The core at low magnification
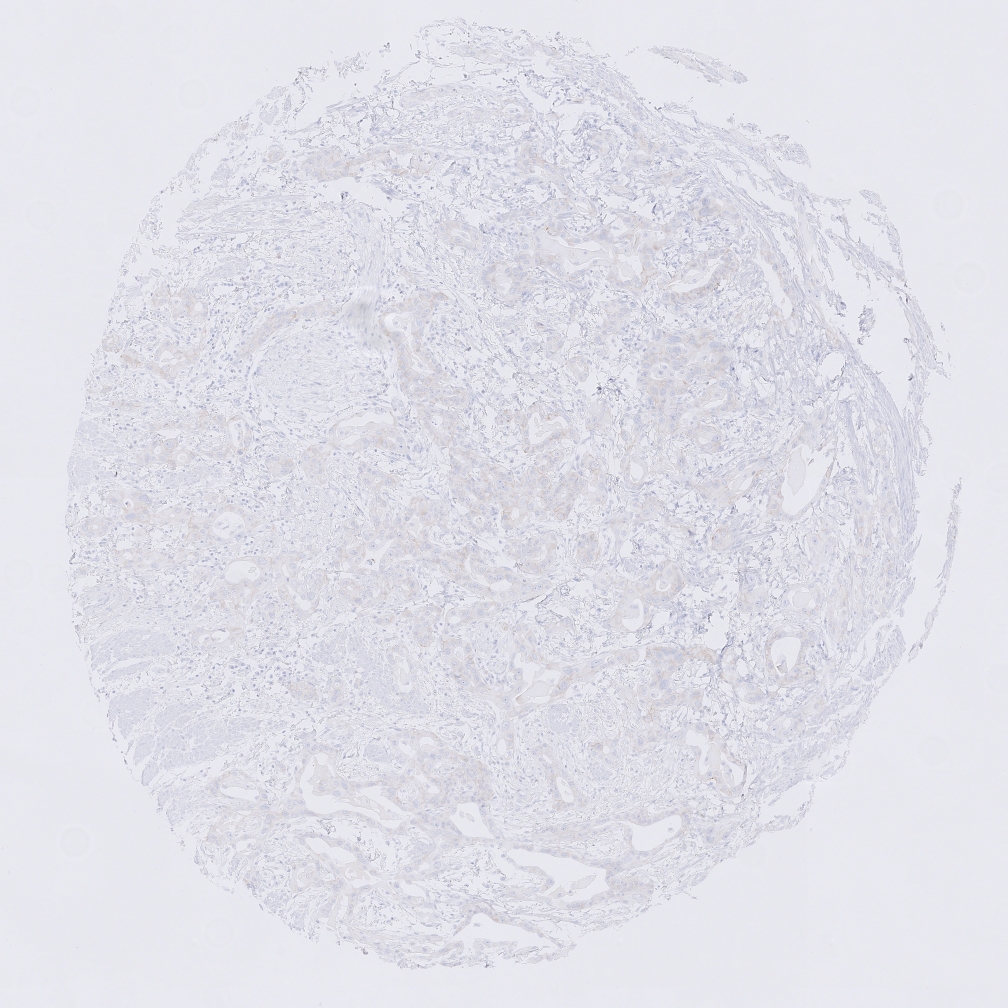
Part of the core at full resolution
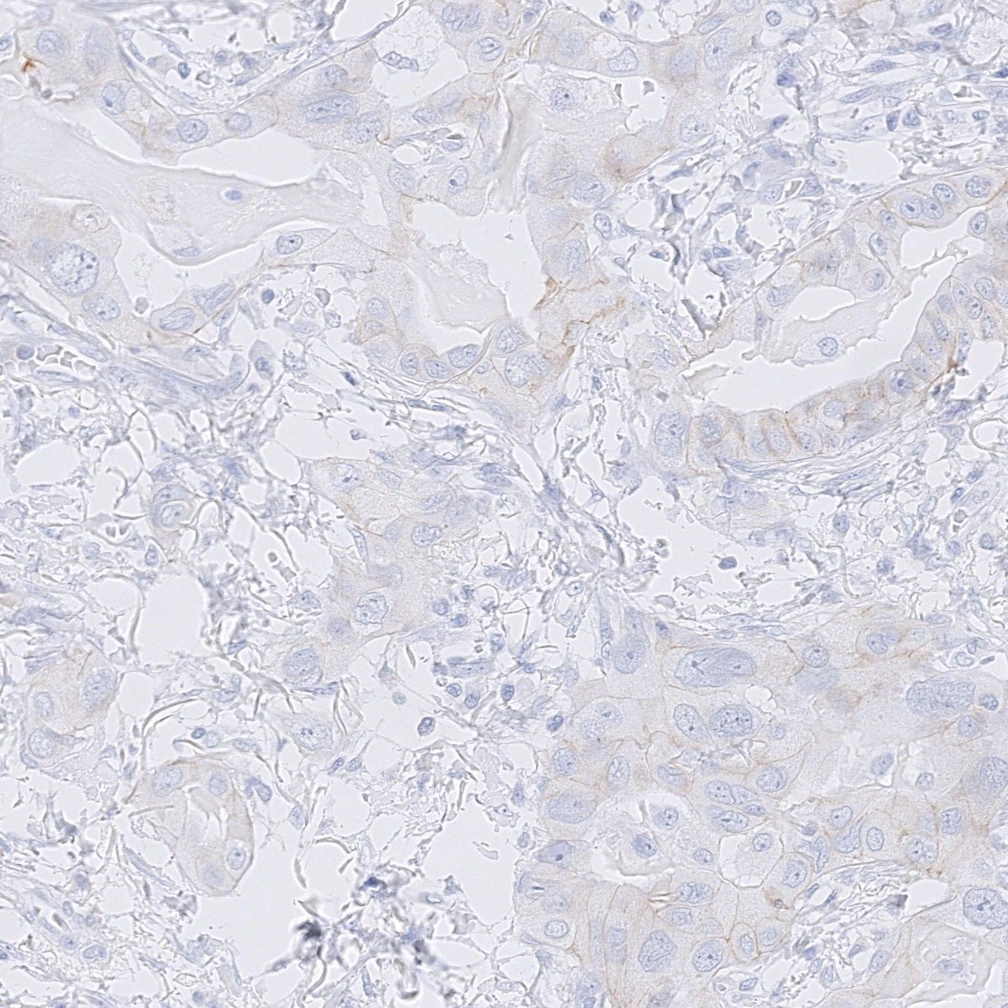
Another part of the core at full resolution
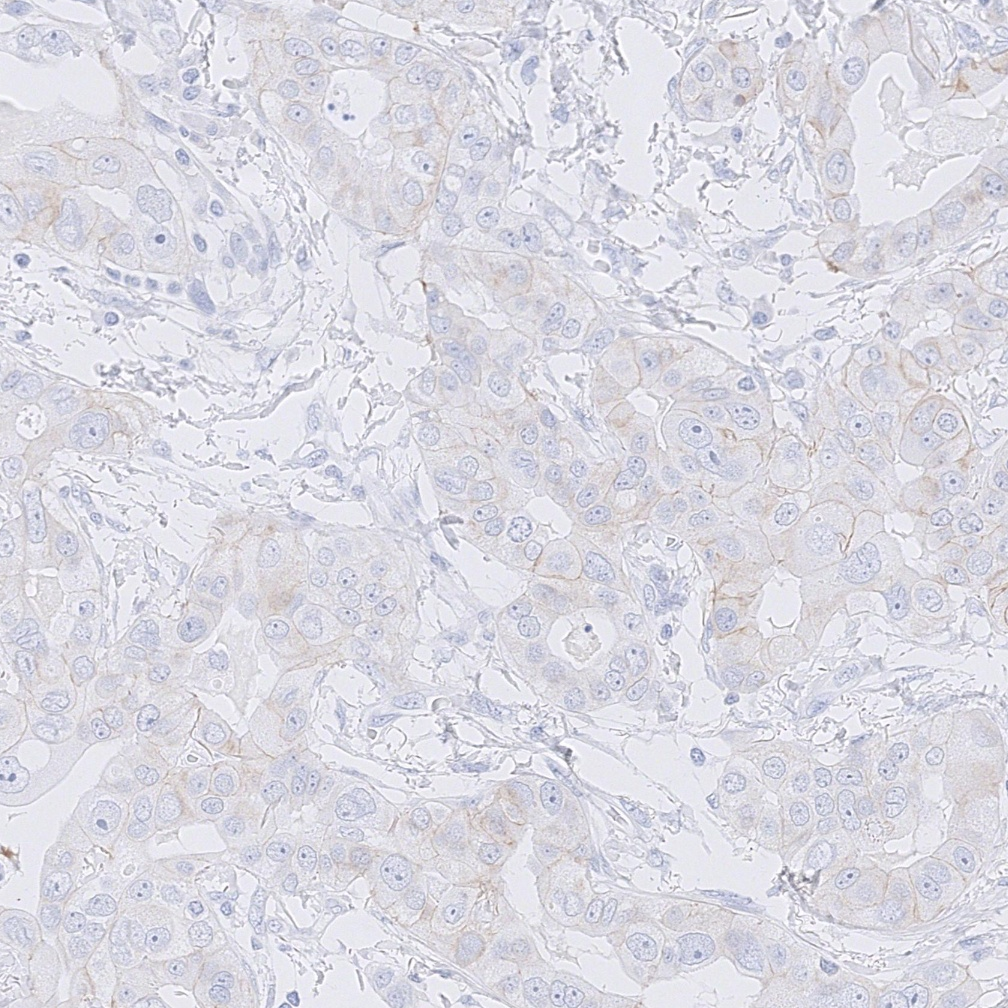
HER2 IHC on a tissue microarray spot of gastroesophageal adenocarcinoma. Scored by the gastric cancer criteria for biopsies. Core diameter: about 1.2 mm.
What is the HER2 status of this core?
The core is HER2-negative.